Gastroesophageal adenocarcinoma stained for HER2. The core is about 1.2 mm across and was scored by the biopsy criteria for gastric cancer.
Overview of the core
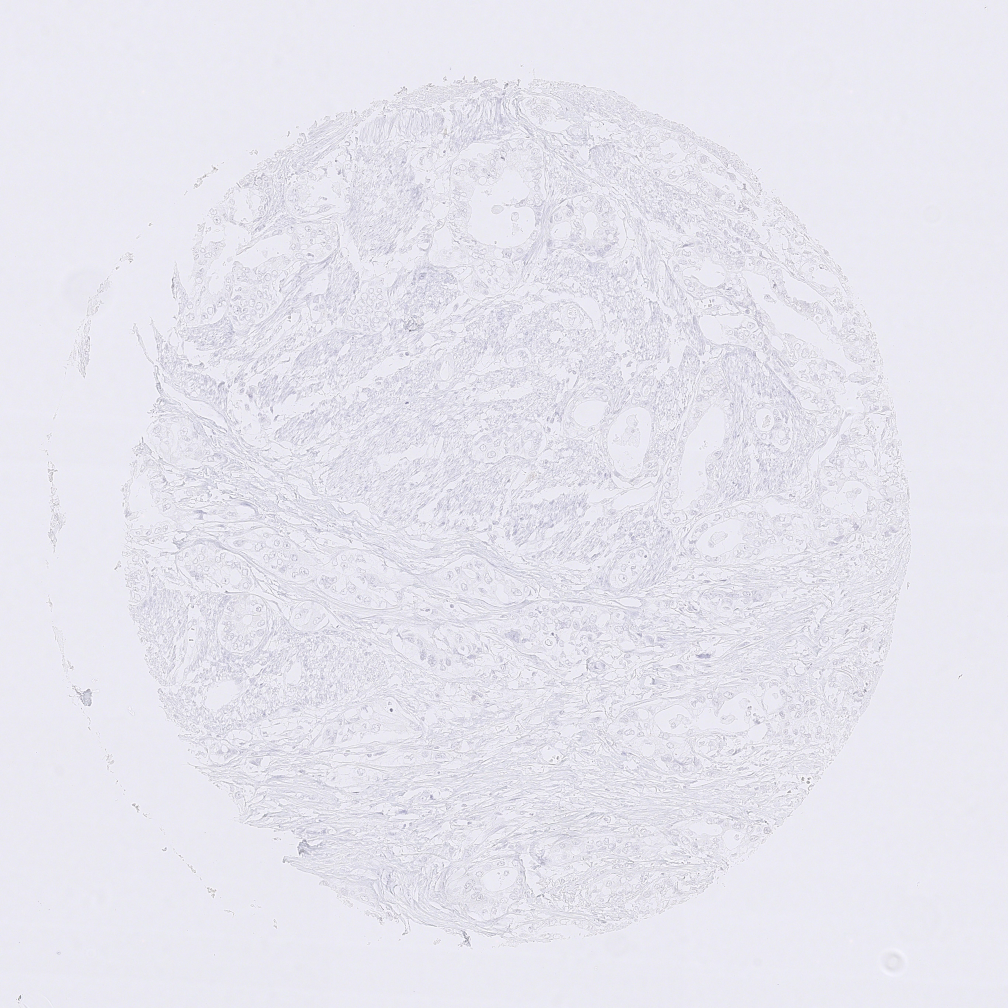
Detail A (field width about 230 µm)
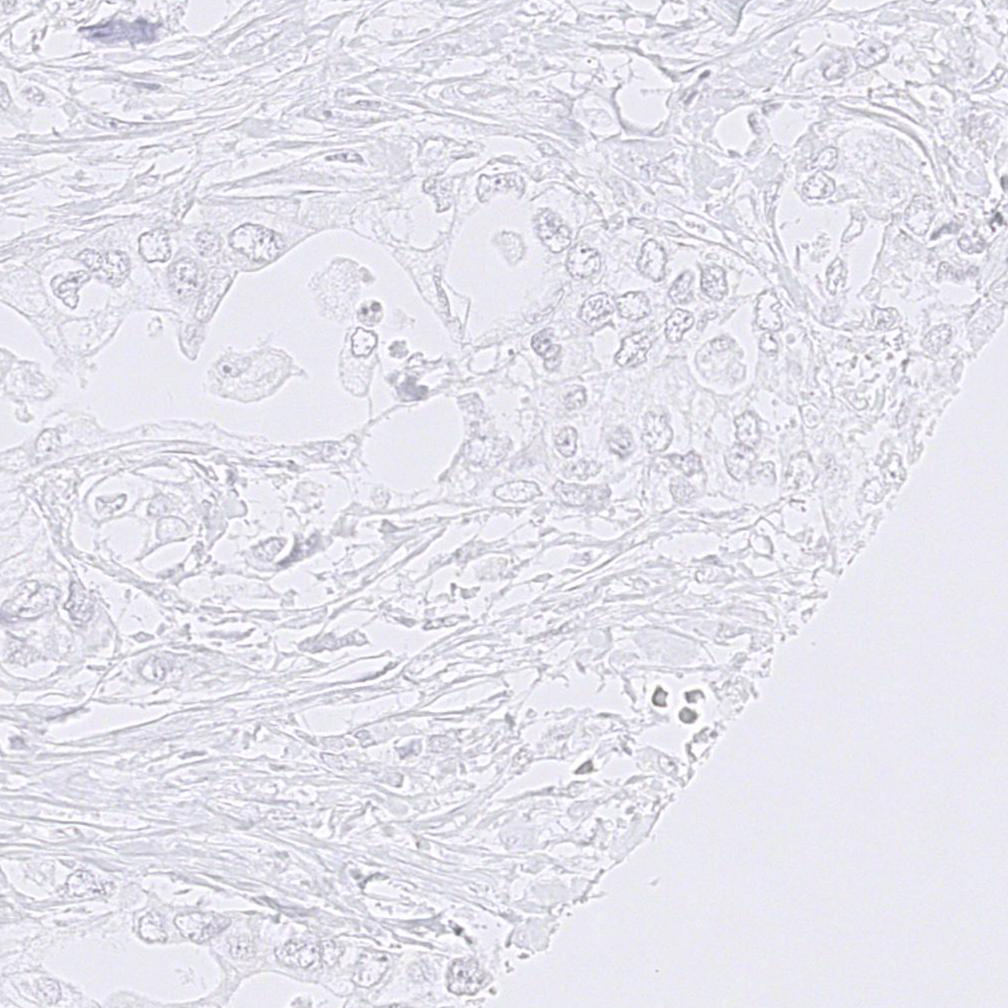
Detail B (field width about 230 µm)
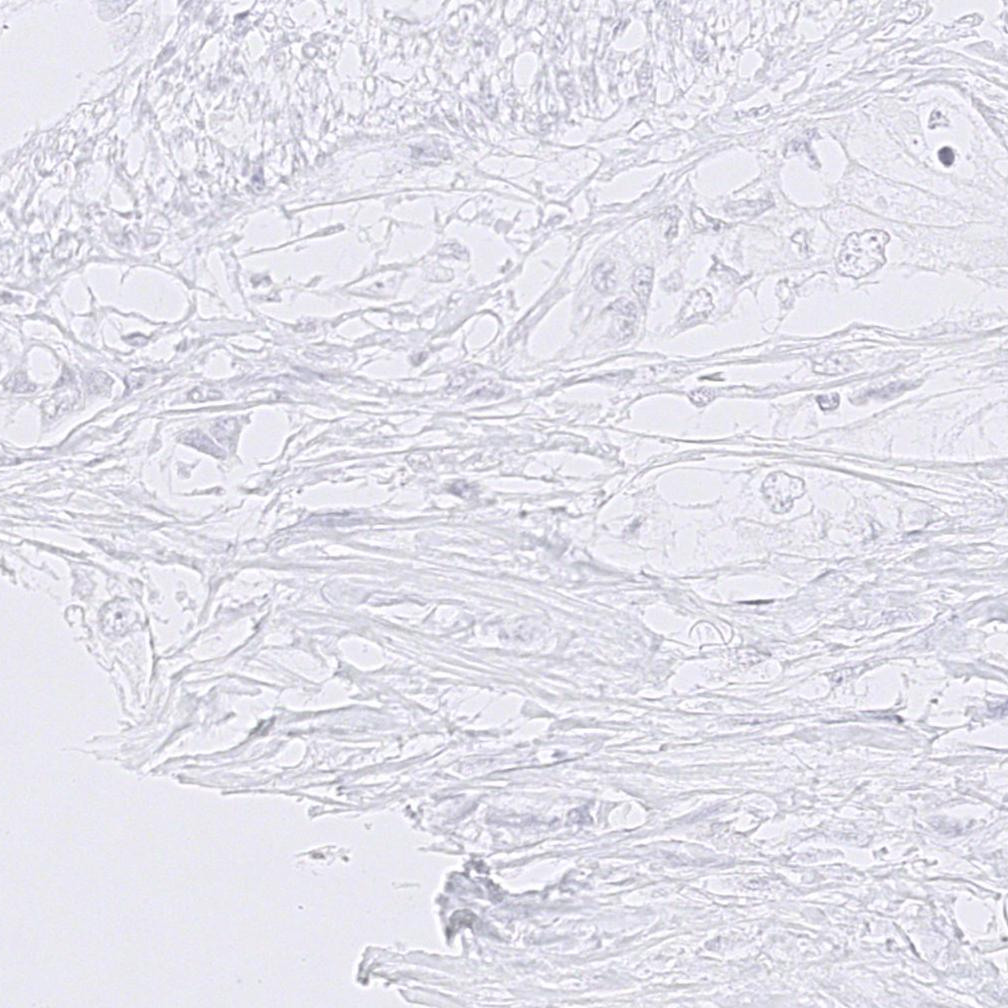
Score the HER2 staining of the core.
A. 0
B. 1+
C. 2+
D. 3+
A. 0